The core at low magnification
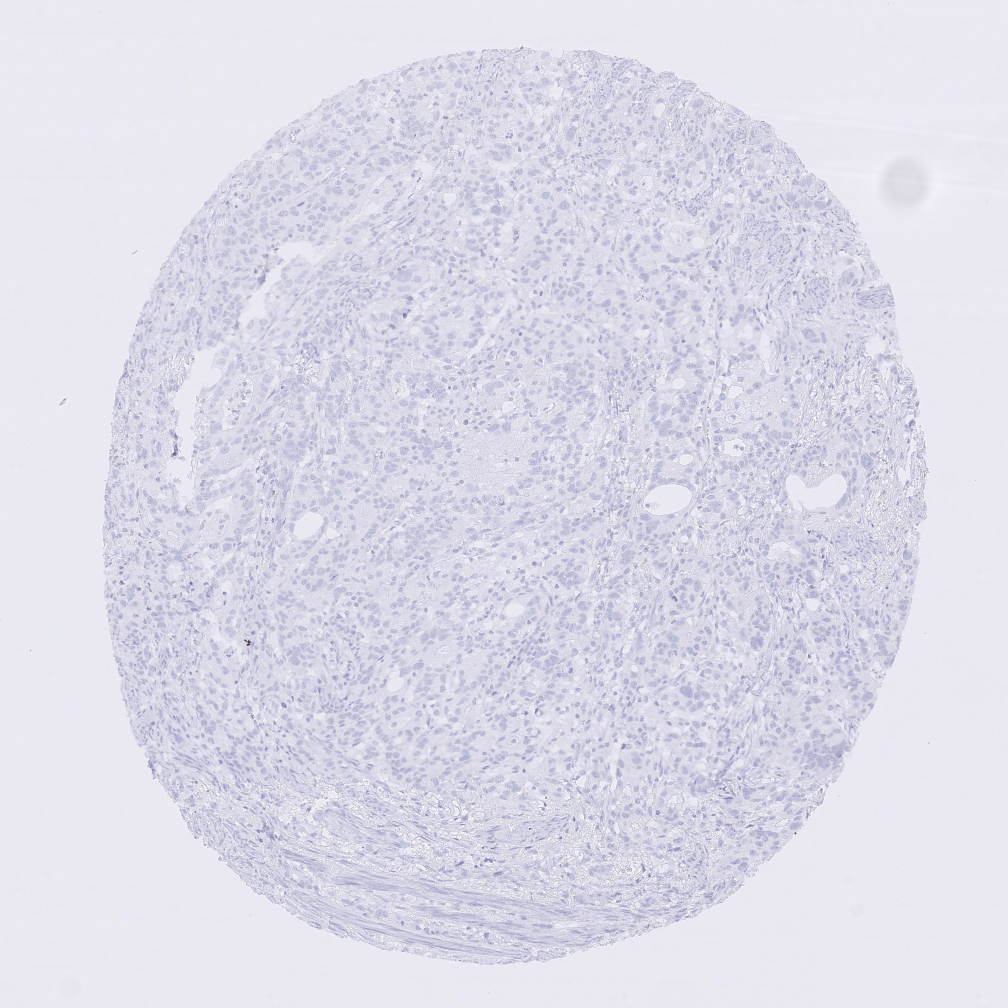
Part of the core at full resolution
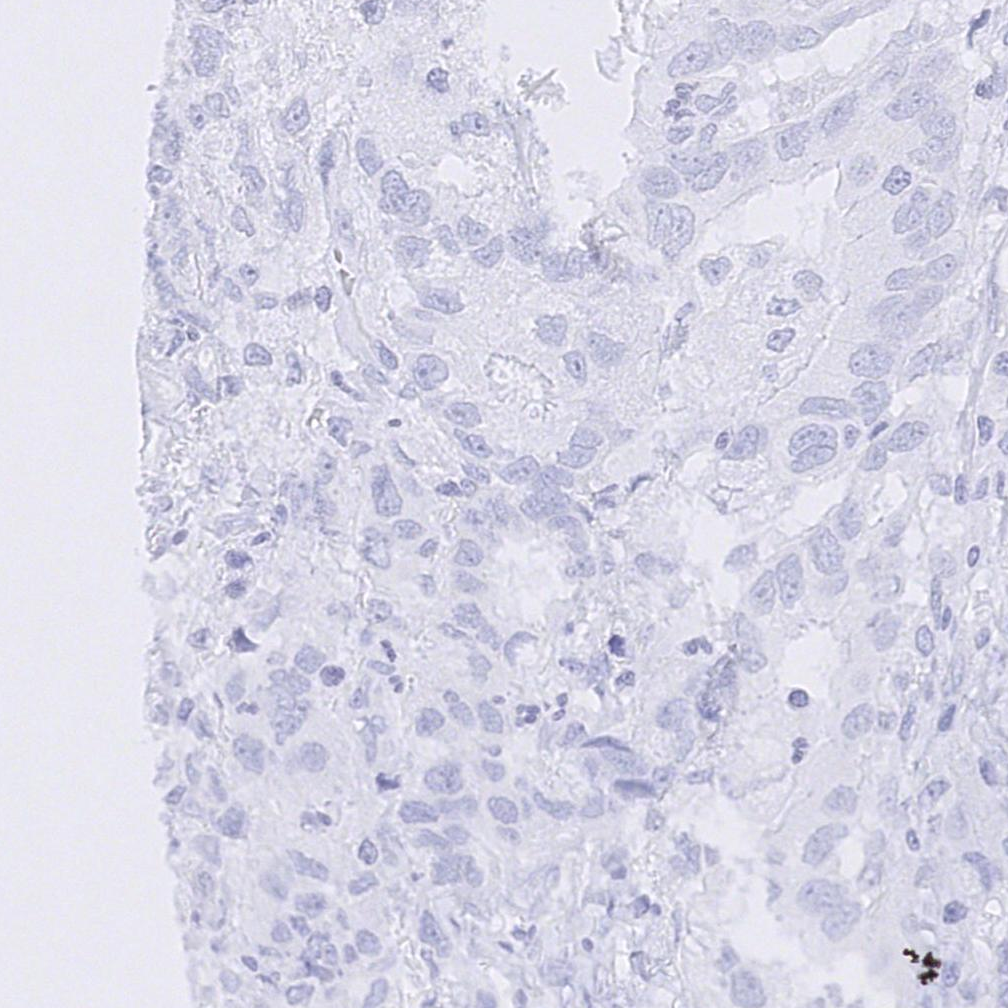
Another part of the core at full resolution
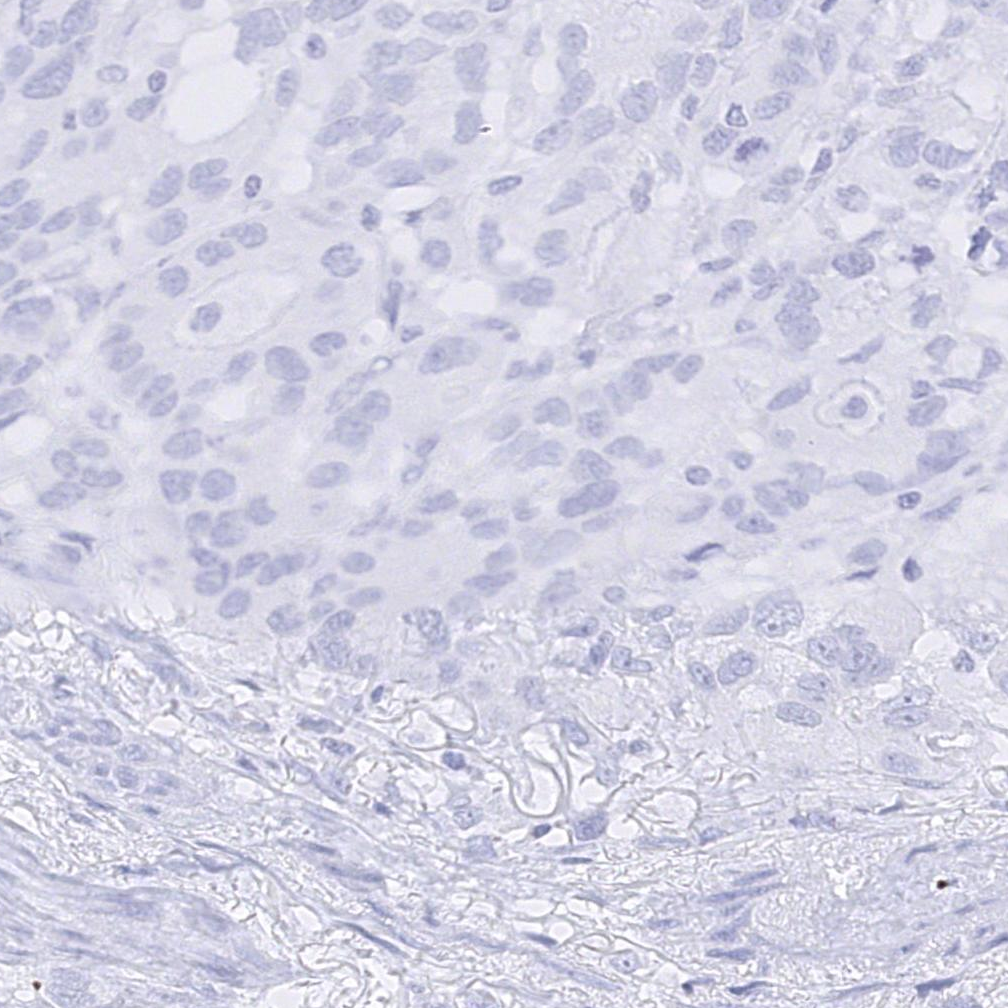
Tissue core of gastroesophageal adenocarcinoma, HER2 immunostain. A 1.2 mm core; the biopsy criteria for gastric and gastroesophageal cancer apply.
{"her2_score": "0", "interpretation": "negative"}